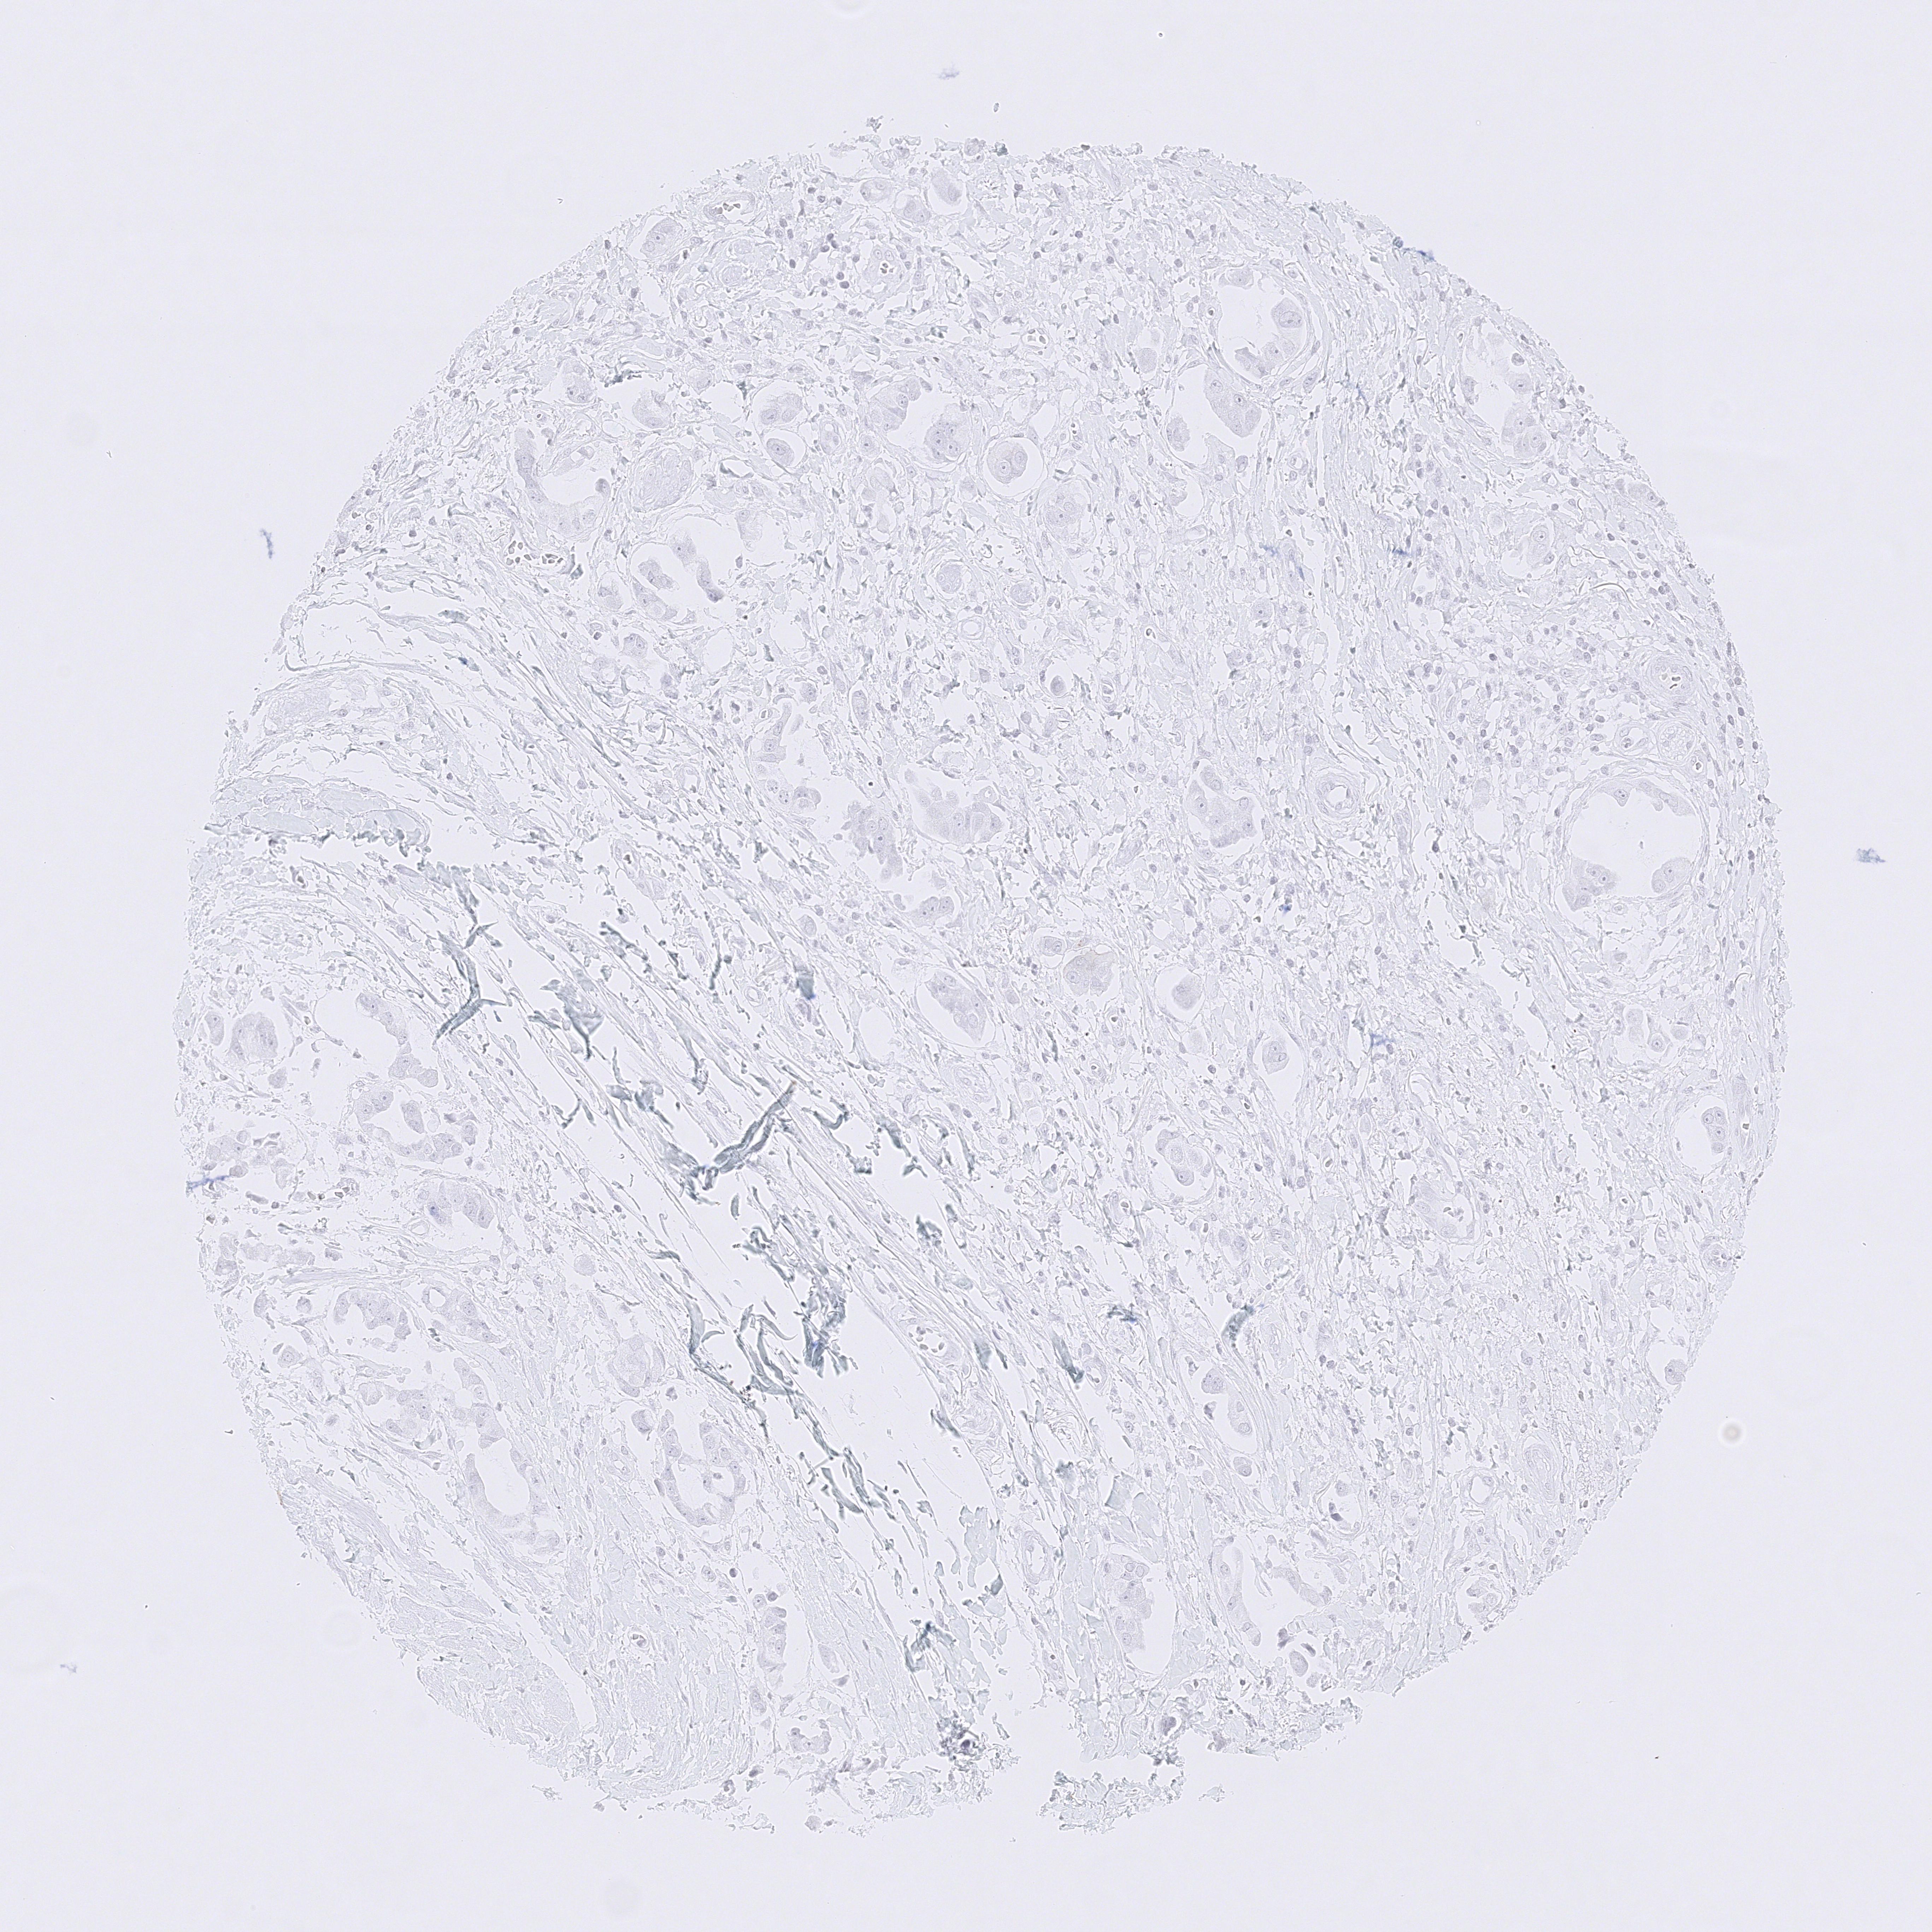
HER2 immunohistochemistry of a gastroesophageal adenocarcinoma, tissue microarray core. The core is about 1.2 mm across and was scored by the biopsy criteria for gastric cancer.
IHC score: 0
Interpretation: negative